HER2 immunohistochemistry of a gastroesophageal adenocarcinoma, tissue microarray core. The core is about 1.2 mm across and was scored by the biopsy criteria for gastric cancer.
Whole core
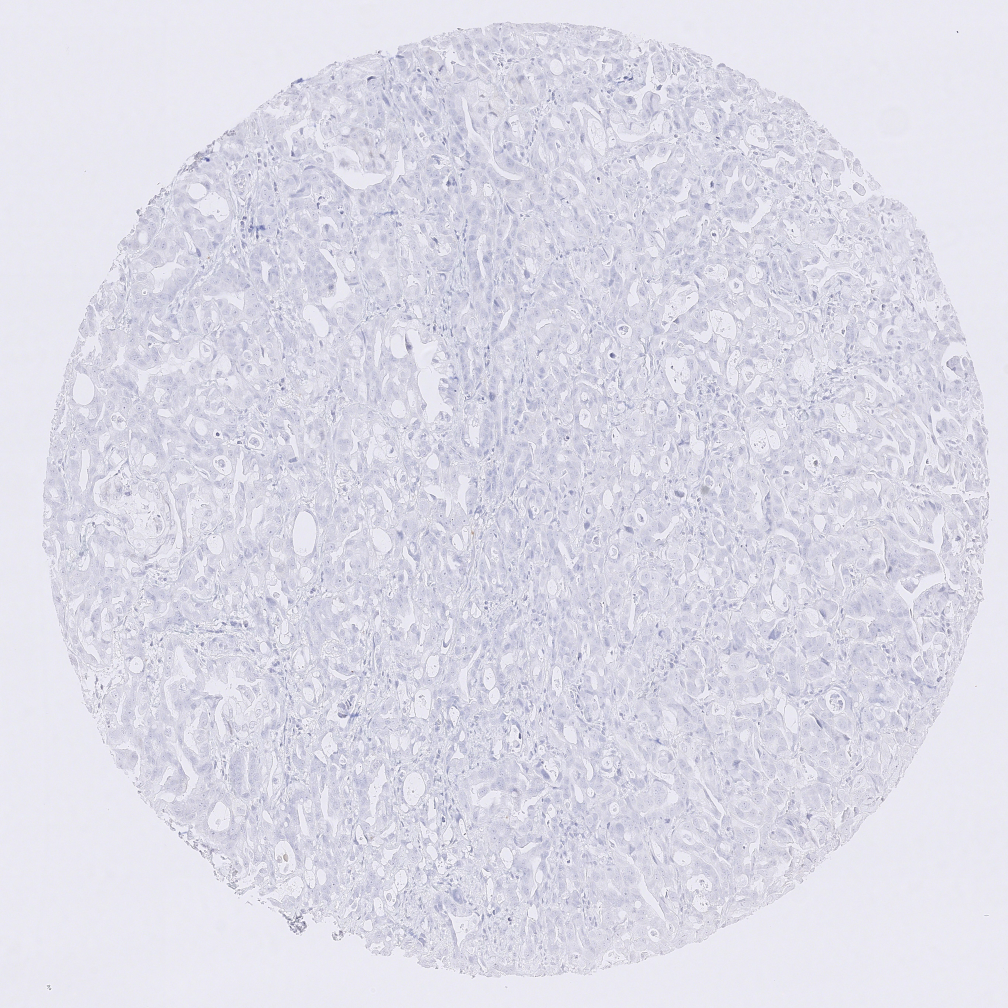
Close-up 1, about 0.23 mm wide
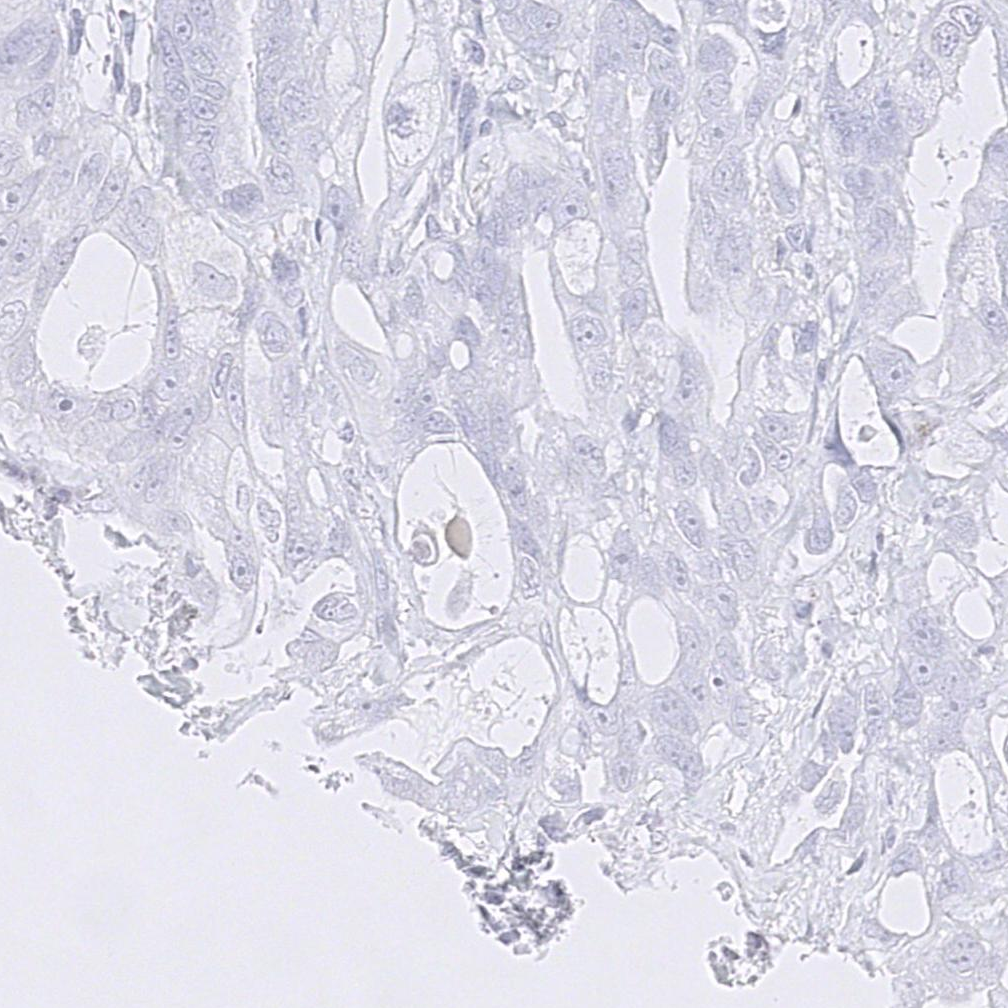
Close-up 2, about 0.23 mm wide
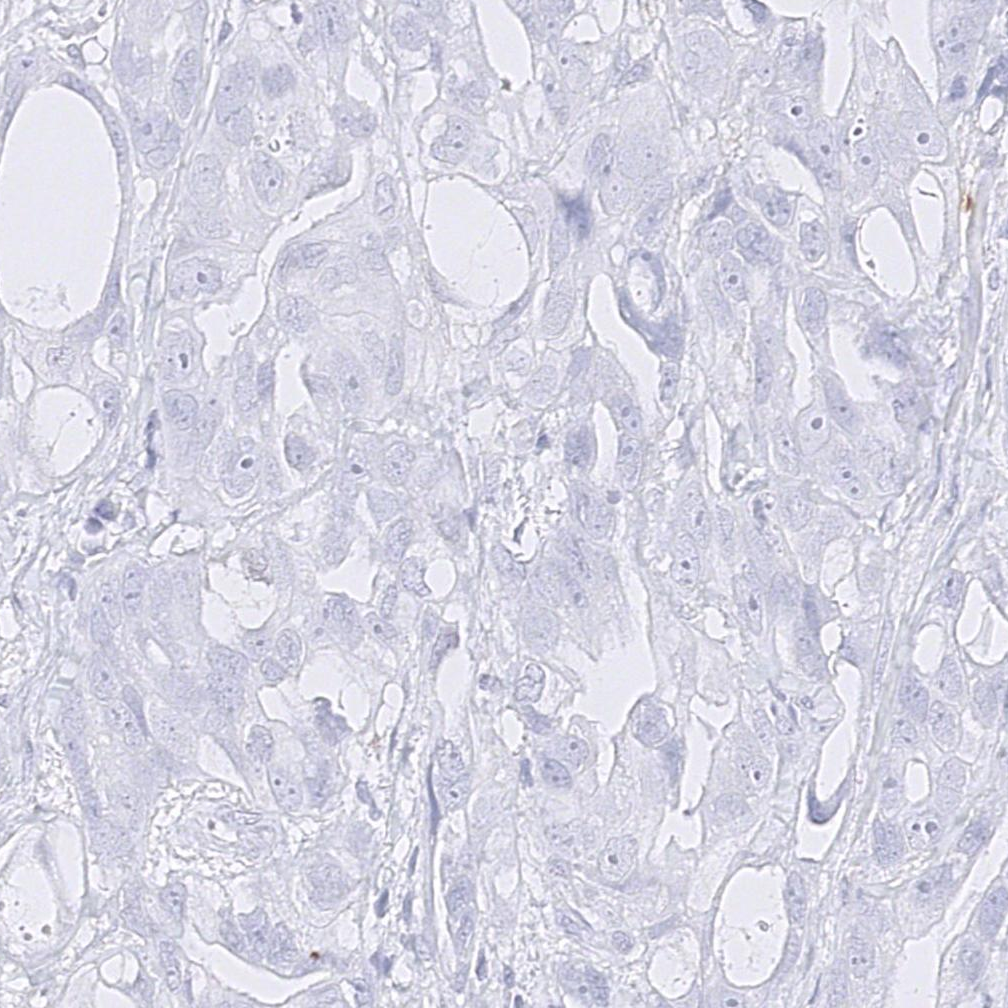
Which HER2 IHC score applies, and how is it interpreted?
HER2 score: 0 (negative).